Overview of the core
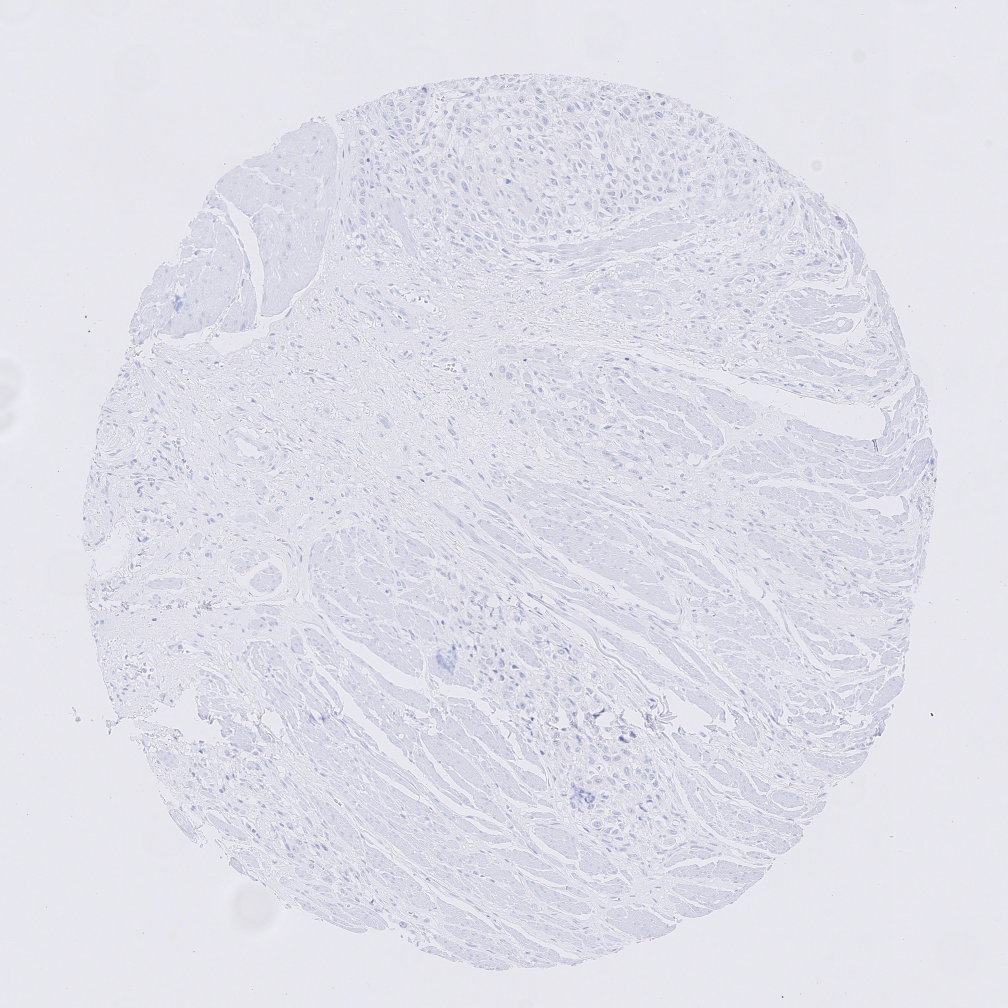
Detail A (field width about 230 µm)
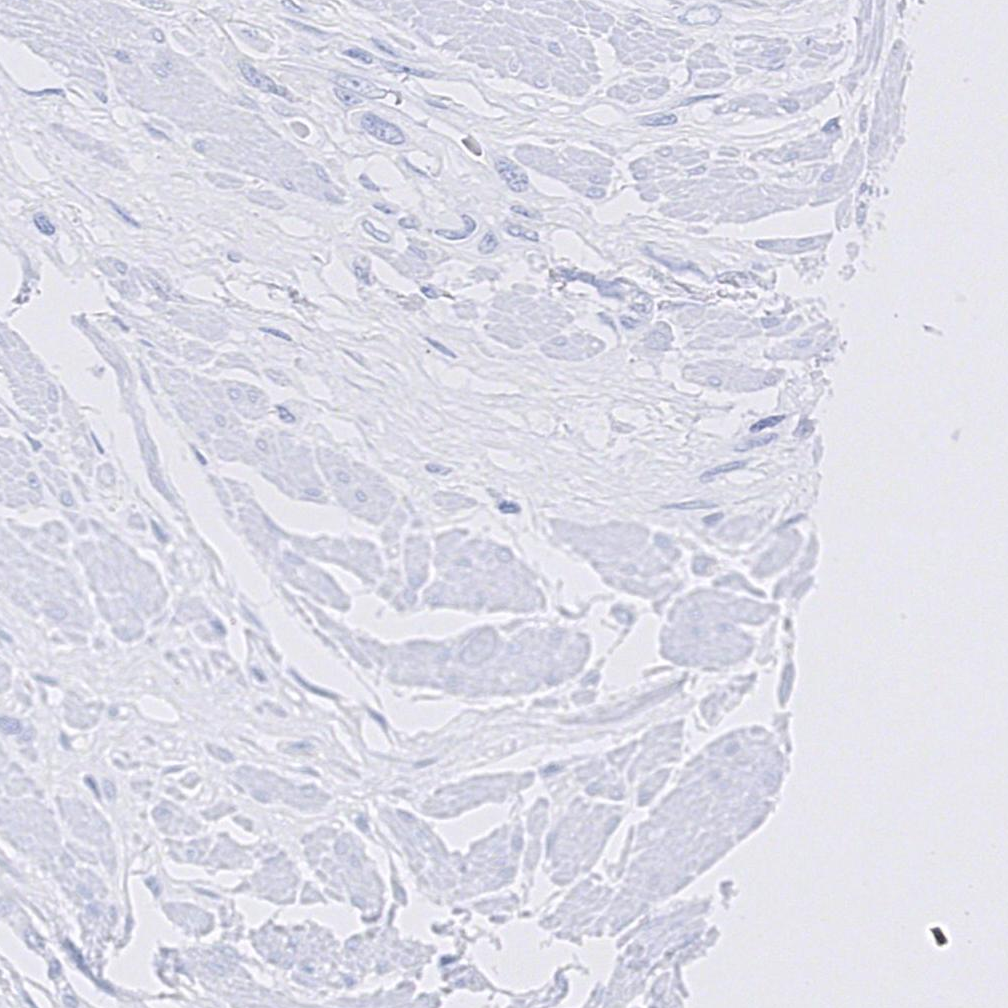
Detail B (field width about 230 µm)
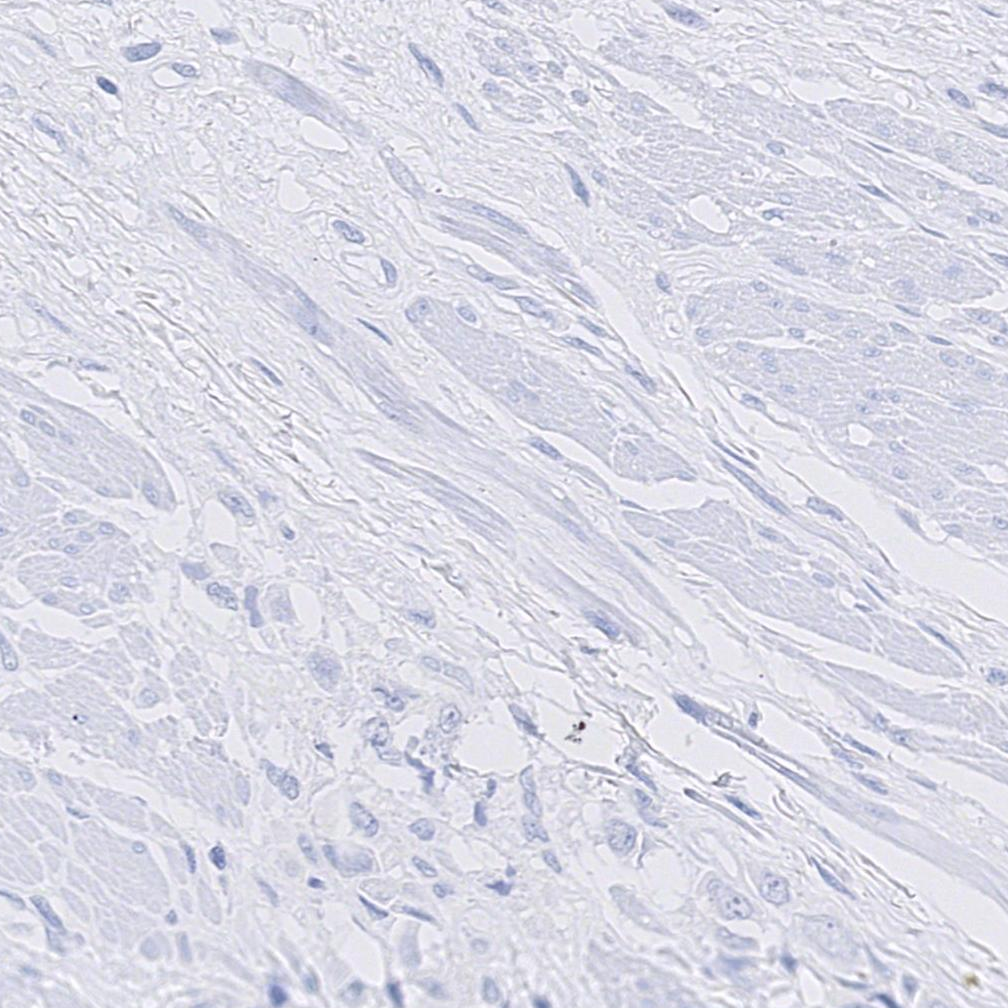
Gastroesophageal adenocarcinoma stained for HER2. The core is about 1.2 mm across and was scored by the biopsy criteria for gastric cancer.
HER2 score: 0
Interpretation: negative